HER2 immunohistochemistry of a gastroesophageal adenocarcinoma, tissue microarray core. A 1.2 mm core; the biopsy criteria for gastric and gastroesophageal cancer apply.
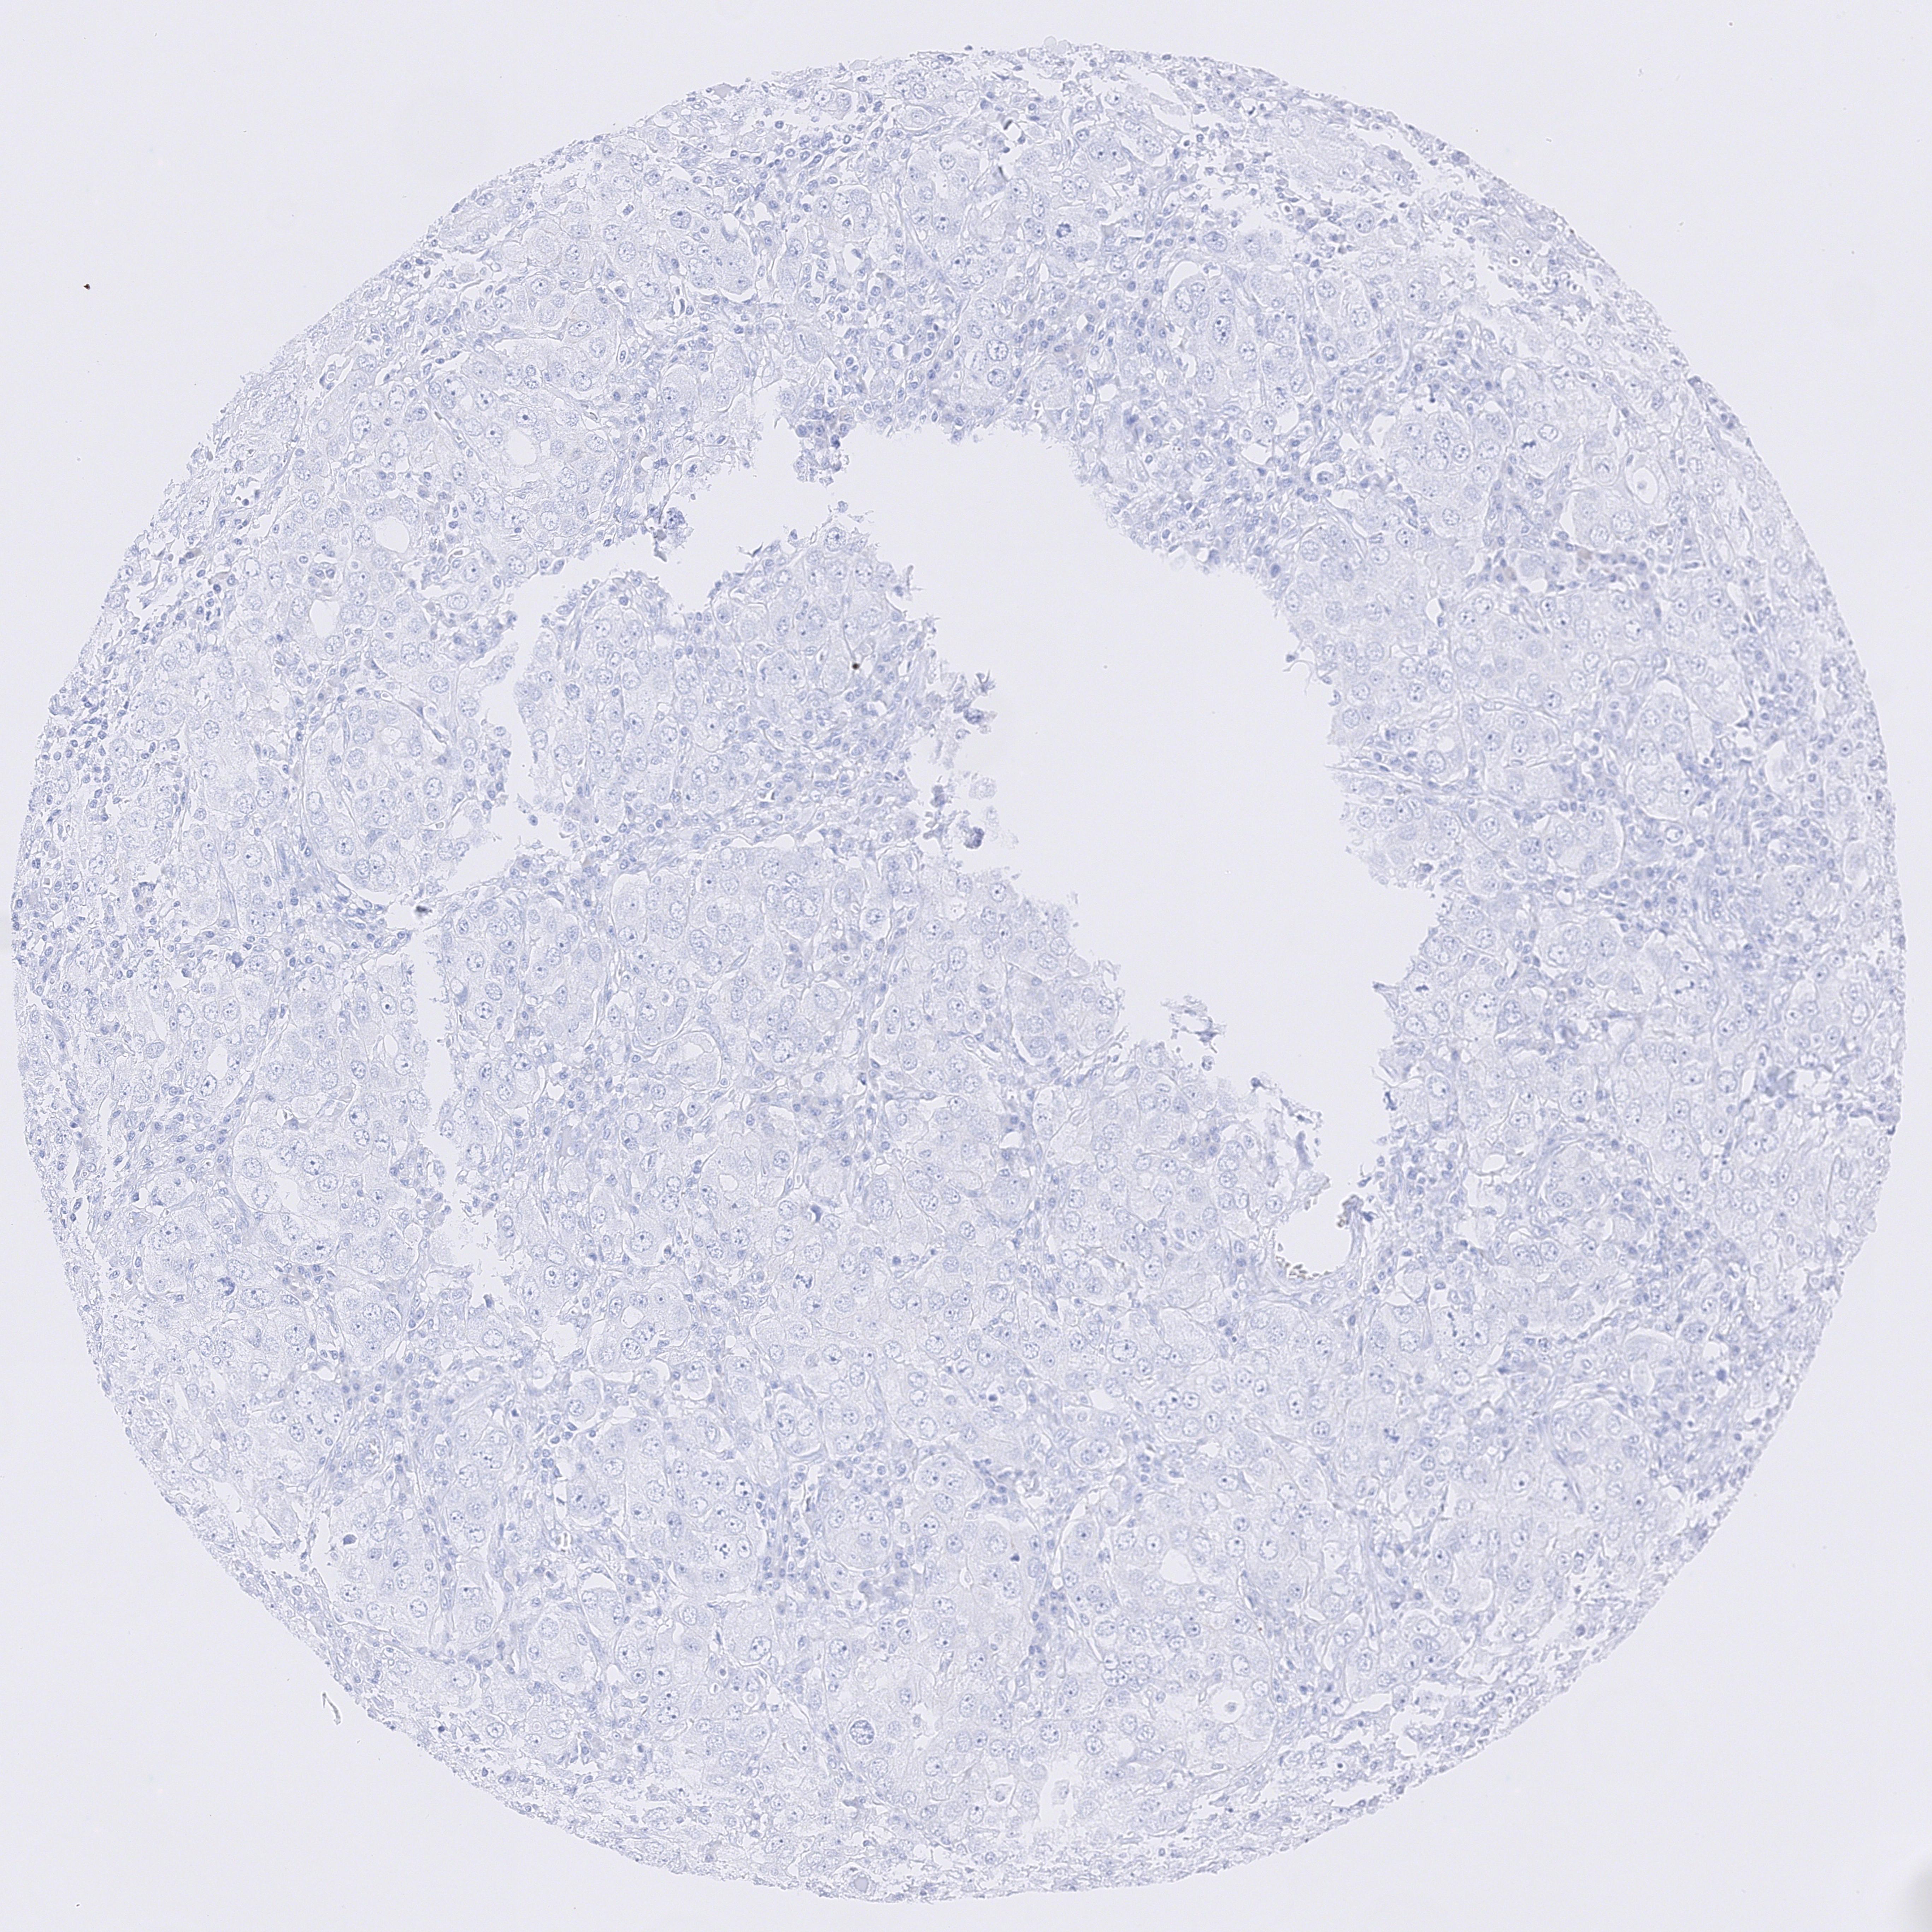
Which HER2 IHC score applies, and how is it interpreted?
Score 0, which is negative.